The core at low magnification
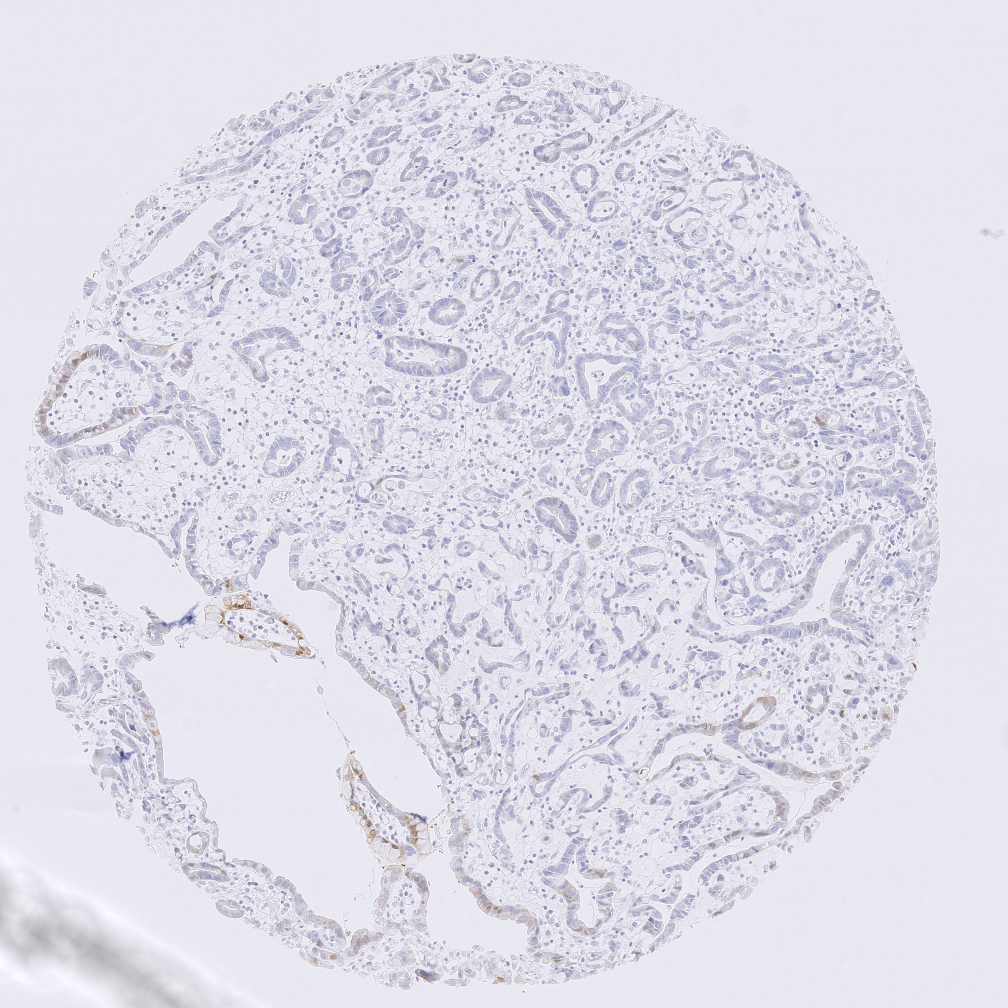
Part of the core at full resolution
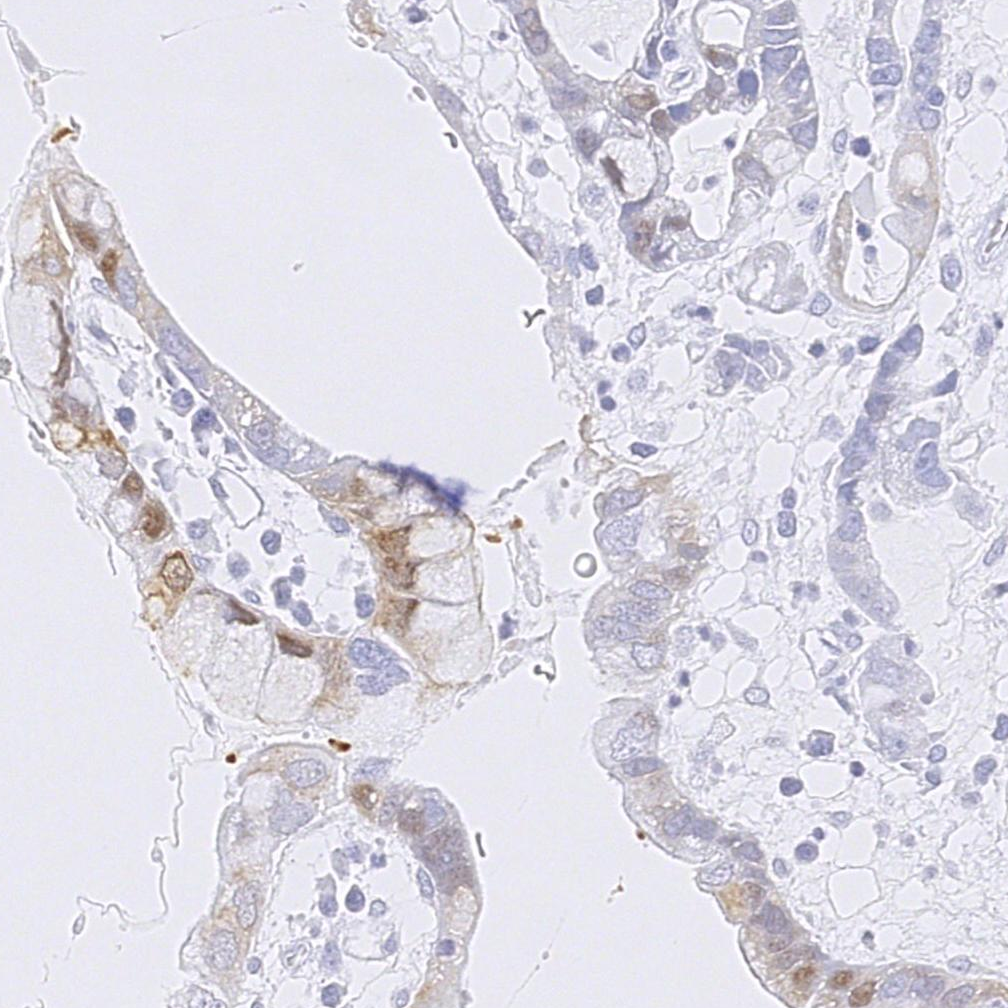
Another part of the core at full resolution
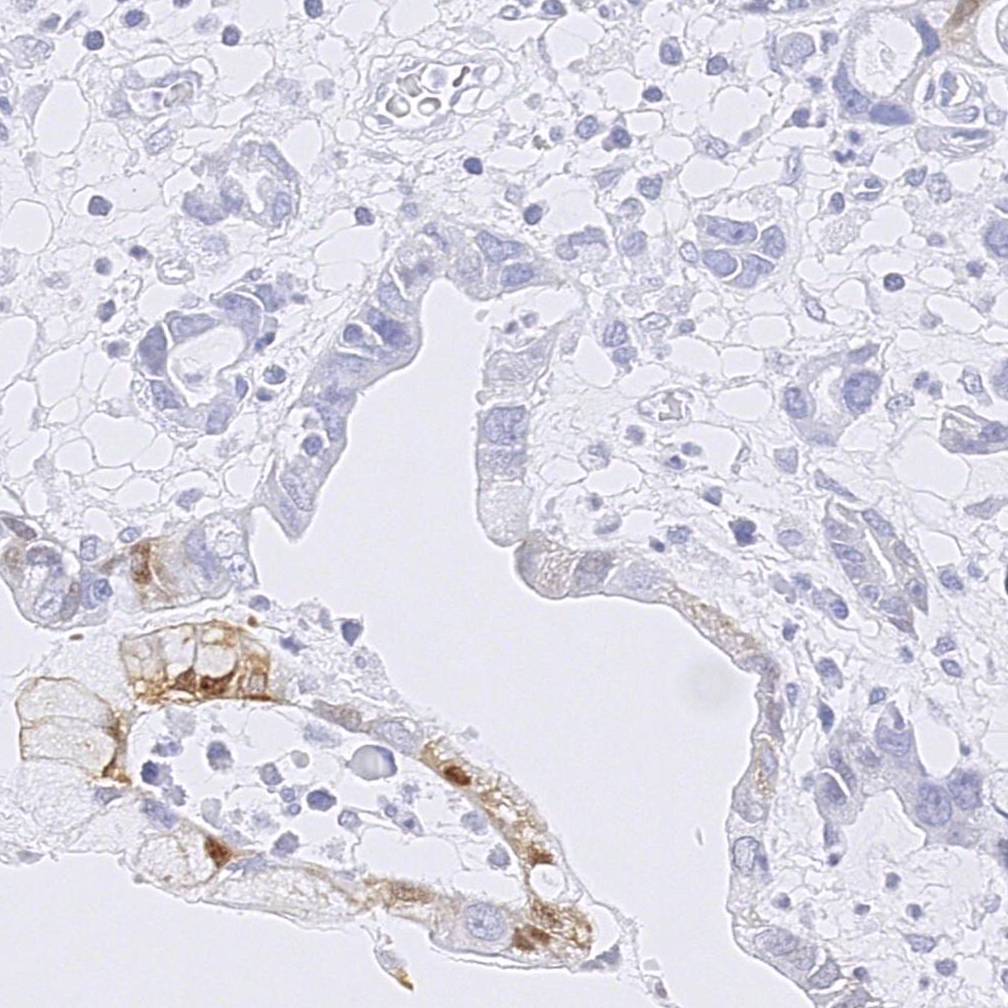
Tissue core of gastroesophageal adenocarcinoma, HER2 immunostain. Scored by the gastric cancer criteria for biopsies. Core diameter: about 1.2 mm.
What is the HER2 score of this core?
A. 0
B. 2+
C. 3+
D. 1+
A. 0